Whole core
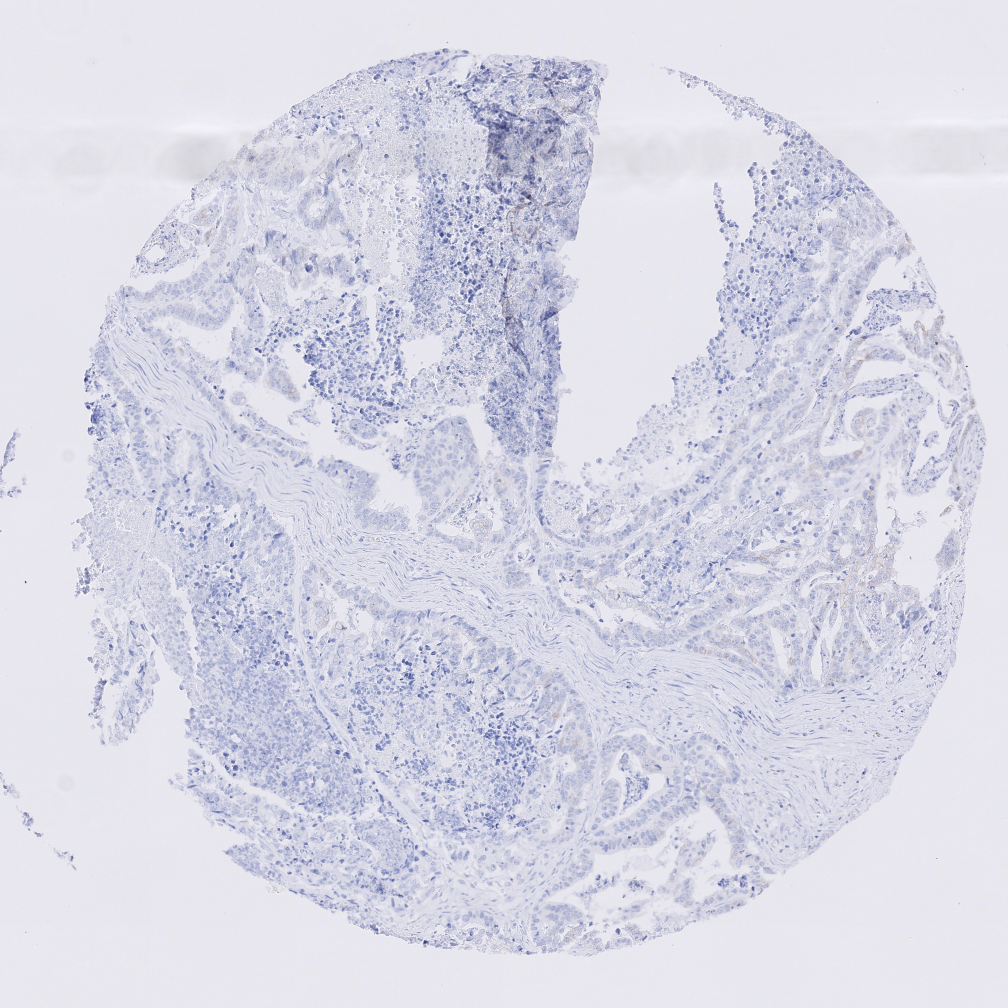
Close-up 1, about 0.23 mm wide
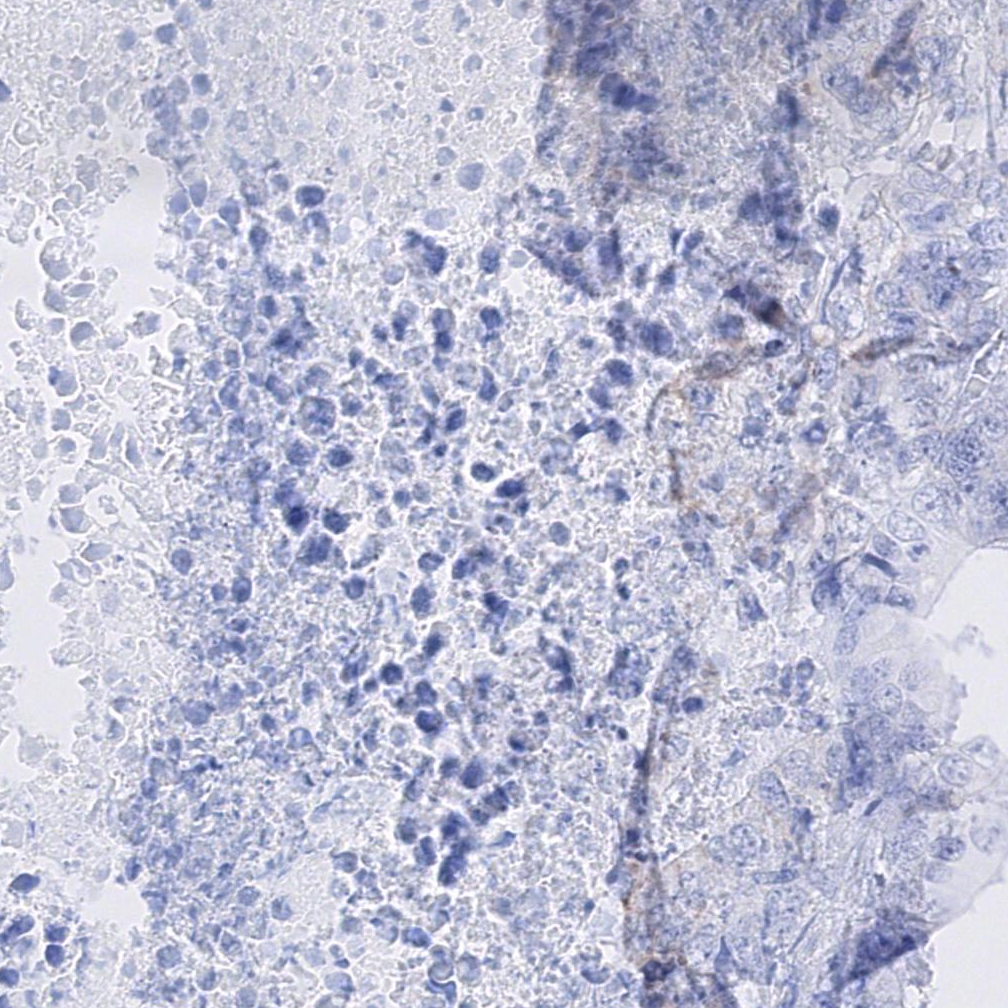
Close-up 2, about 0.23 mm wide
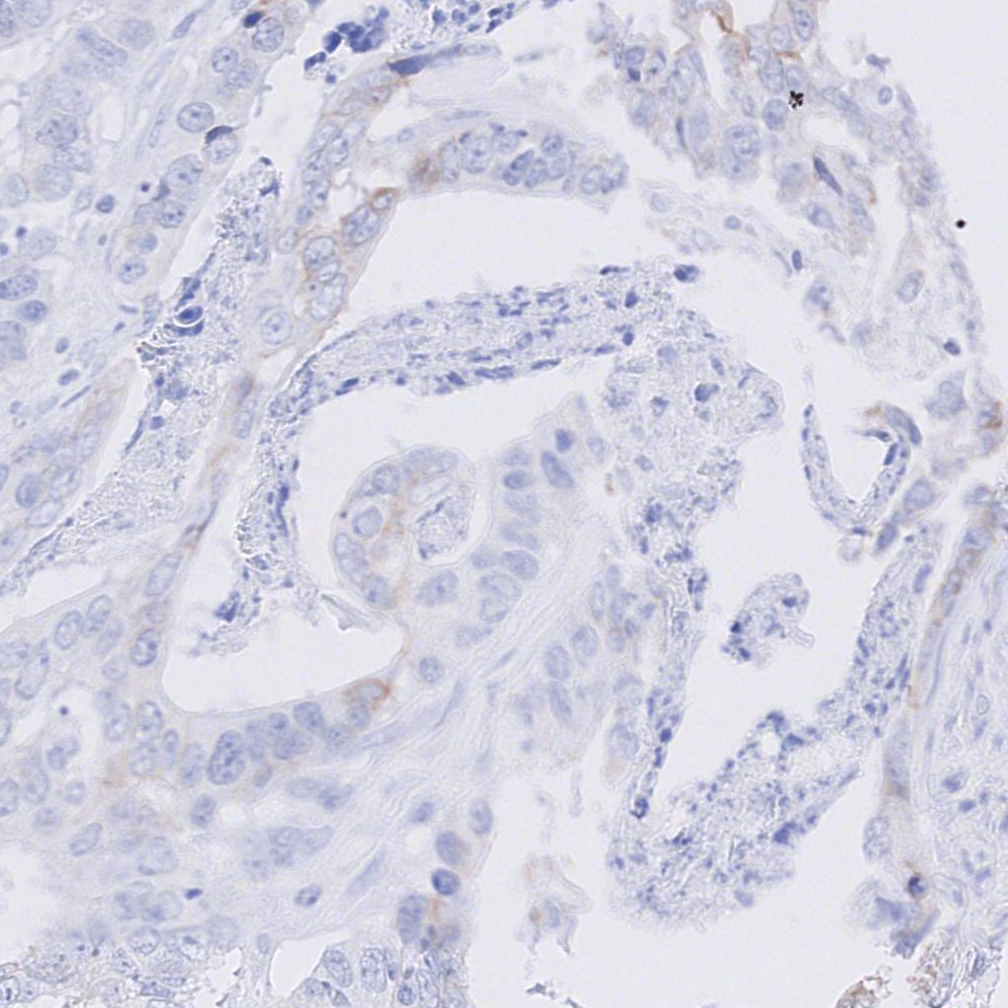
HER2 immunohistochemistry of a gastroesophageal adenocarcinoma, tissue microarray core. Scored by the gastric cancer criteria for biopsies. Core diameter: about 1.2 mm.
HER2 IHC score: 1+
Interpretation: negative